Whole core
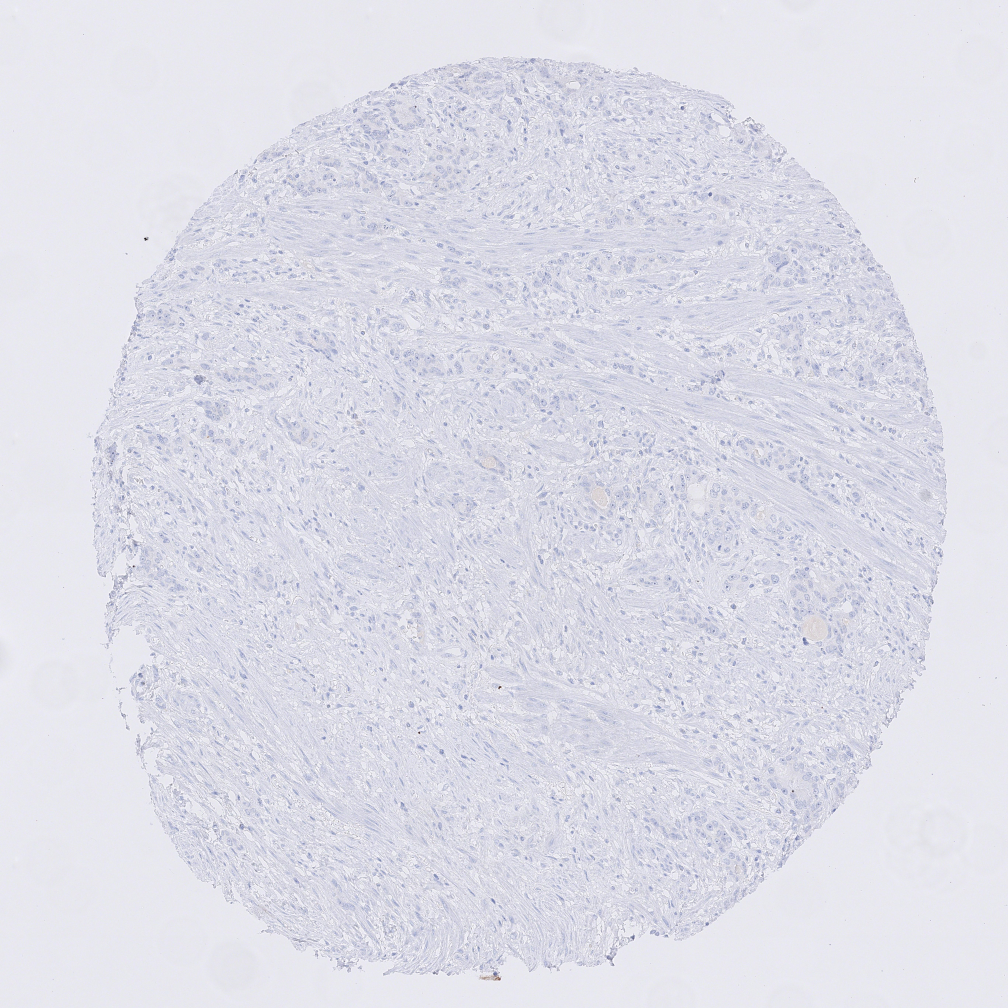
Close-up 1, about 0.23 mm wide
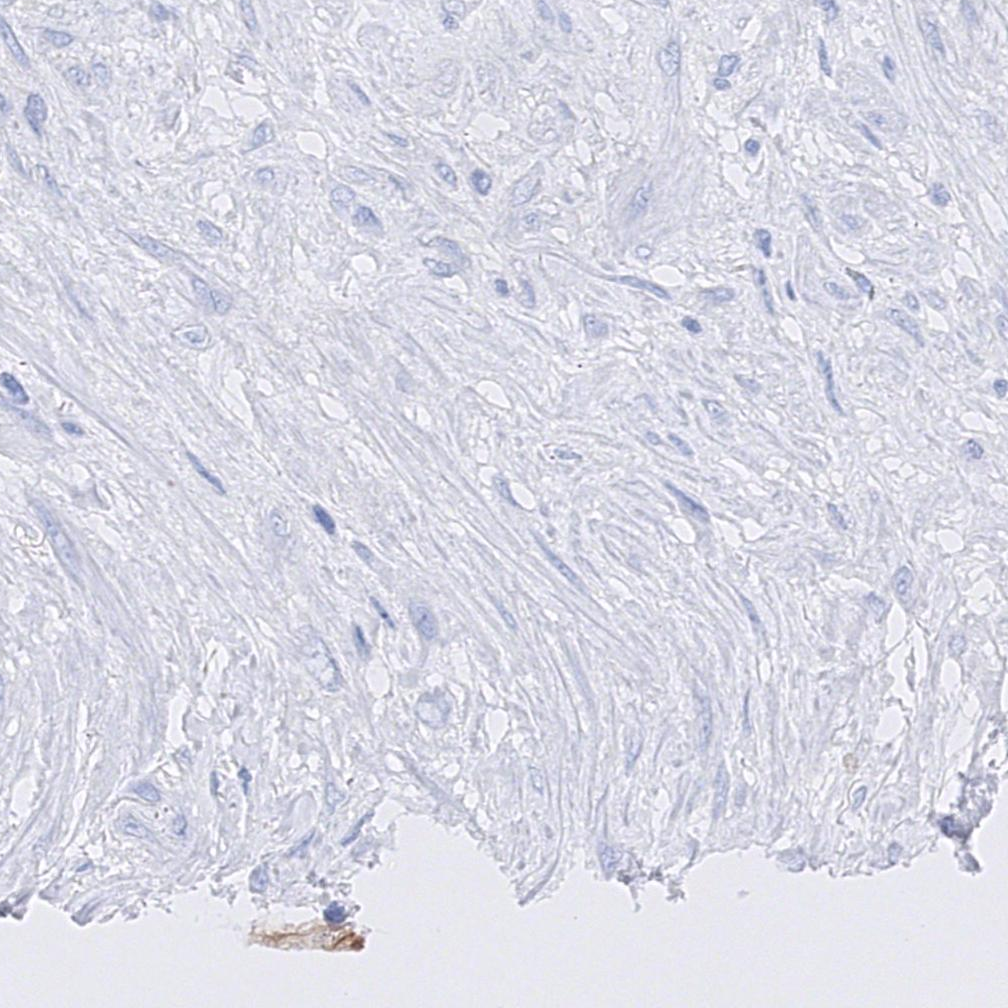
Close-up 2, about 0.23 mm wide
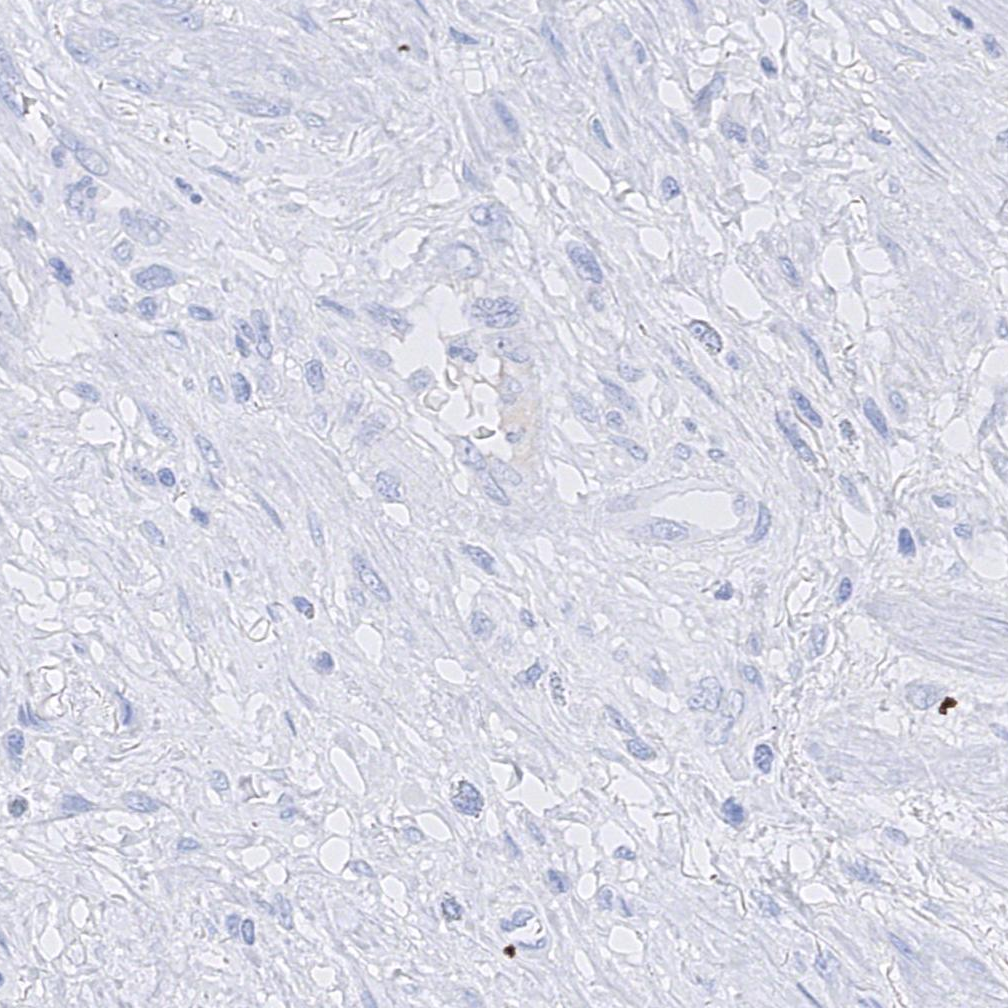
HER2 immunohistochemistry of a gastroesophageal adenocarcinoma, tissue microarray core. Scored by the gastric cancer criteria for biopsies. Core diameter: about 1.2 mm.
This core's HER2 status is negative.